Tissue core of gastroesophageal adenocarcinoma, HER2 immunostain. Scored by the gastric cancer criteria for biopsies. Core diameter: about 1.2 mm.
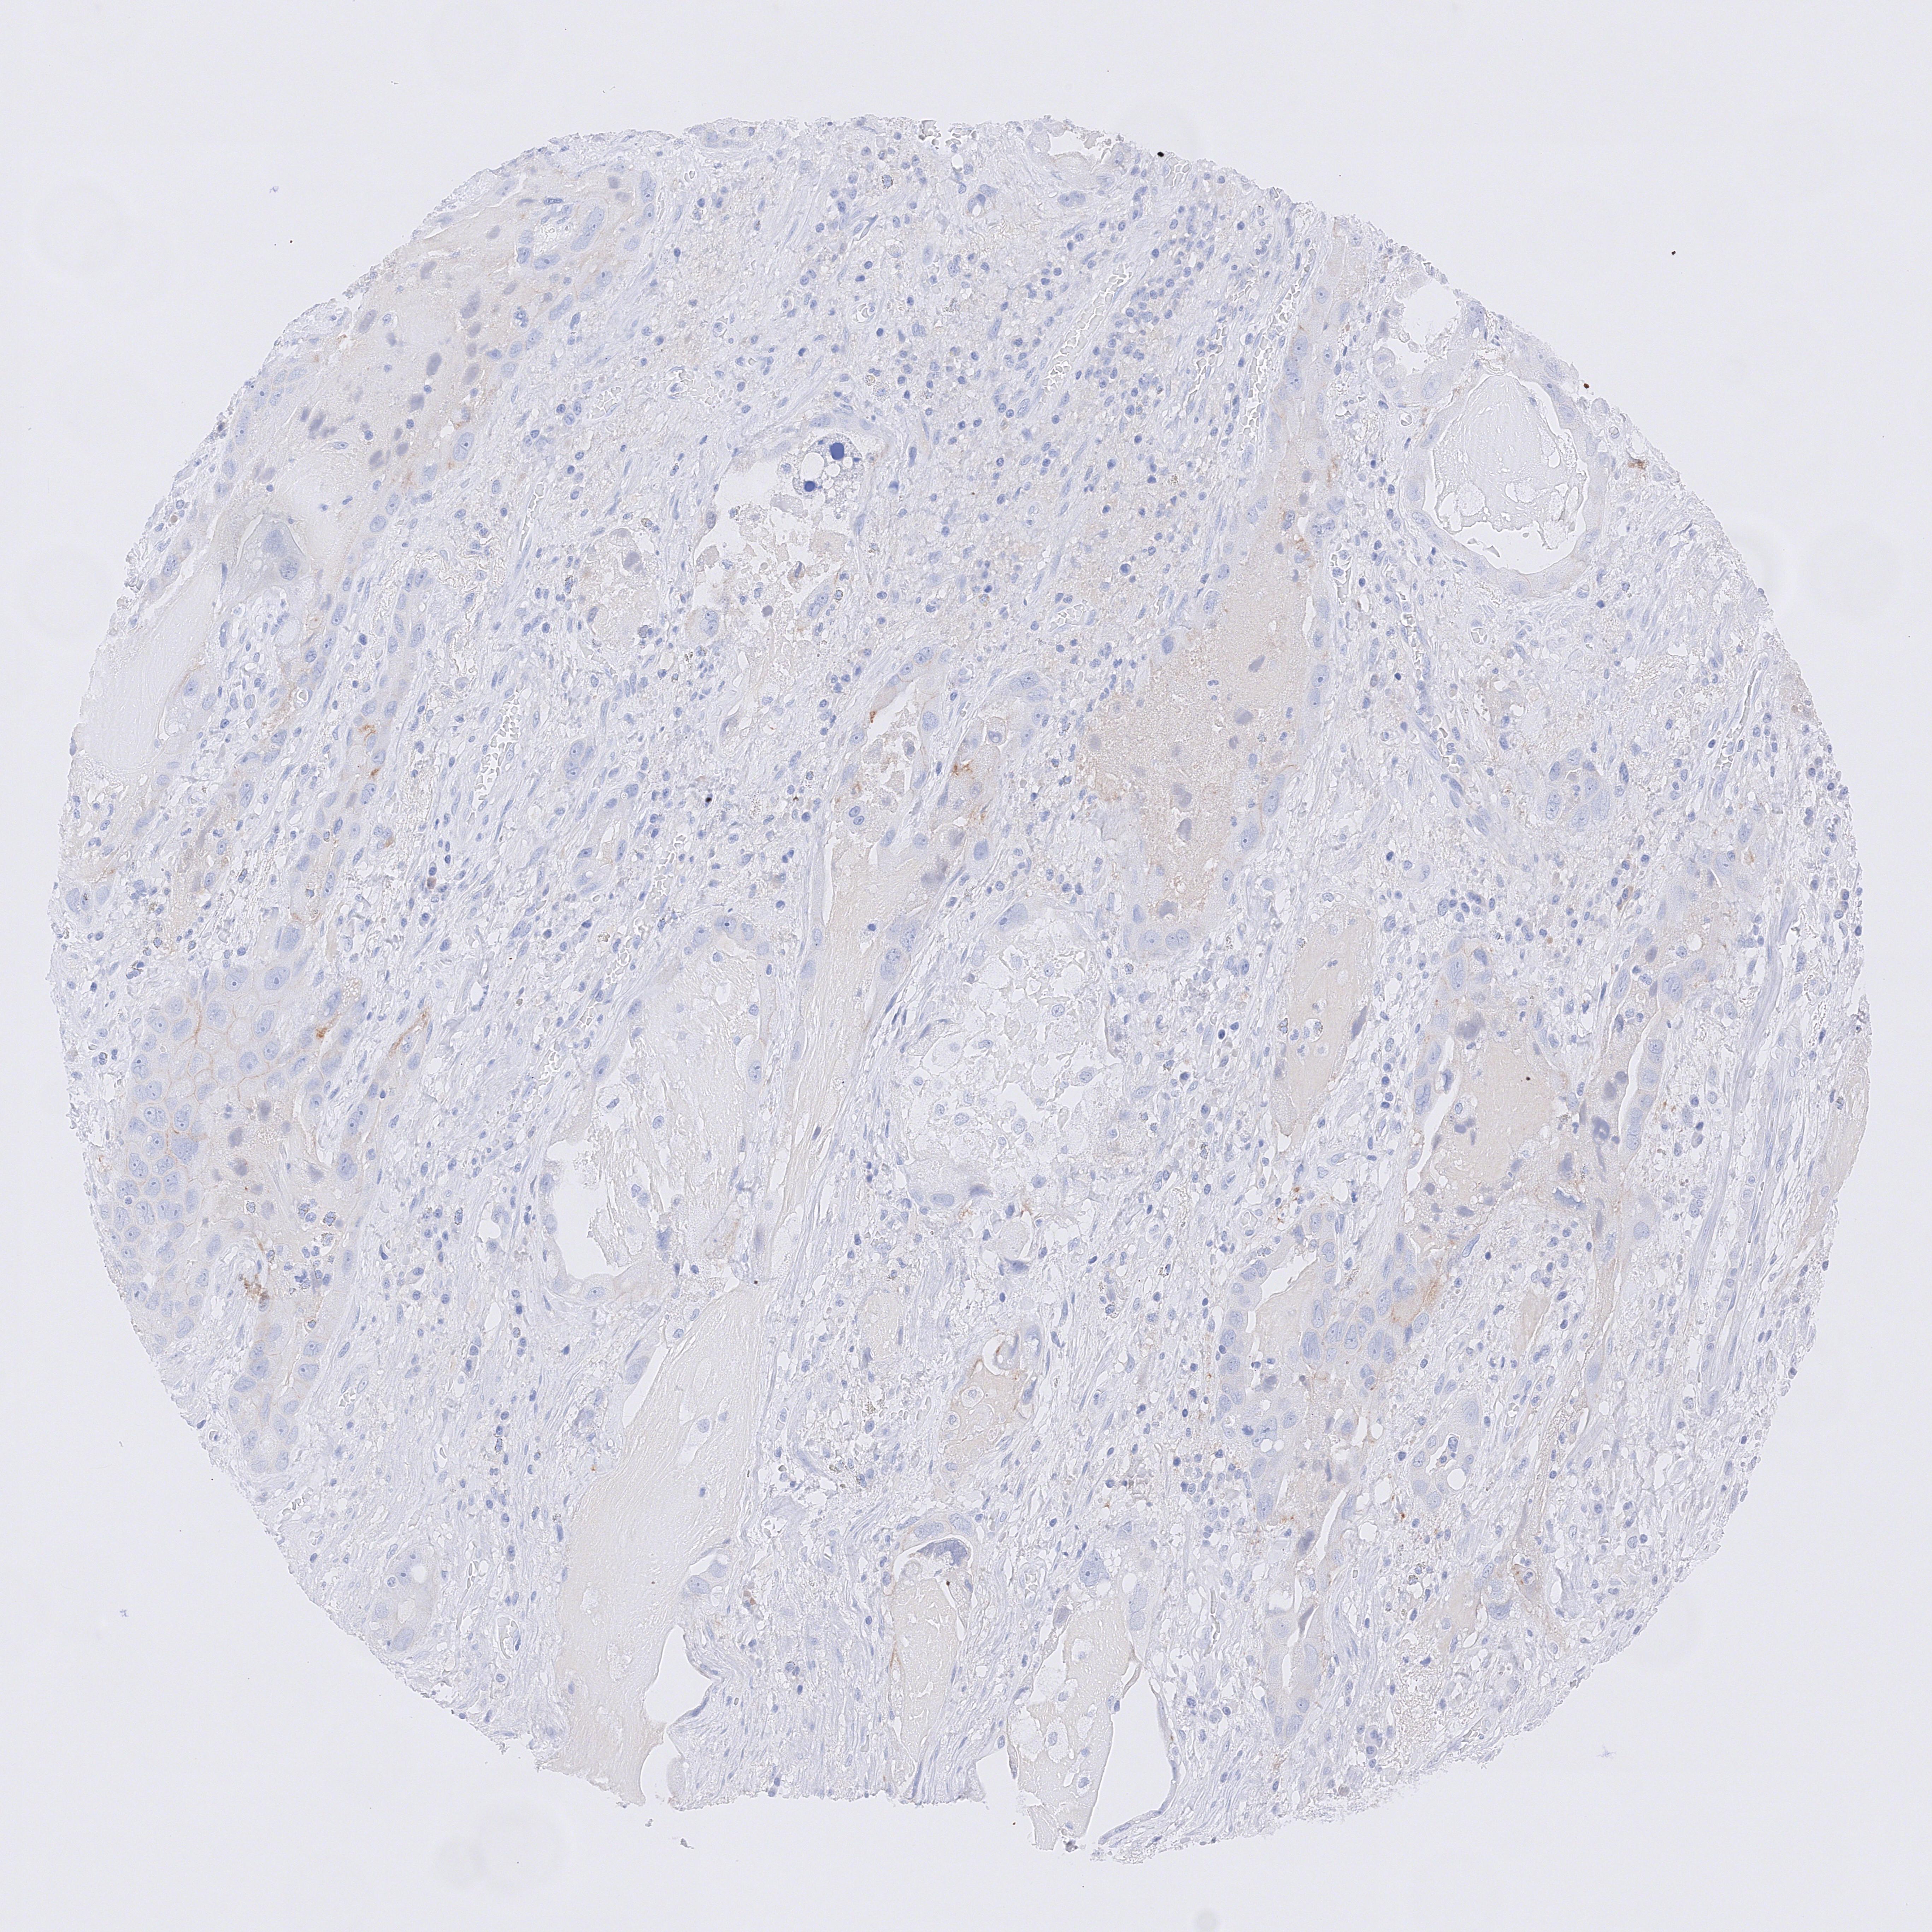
This core's HER2 status is negative.